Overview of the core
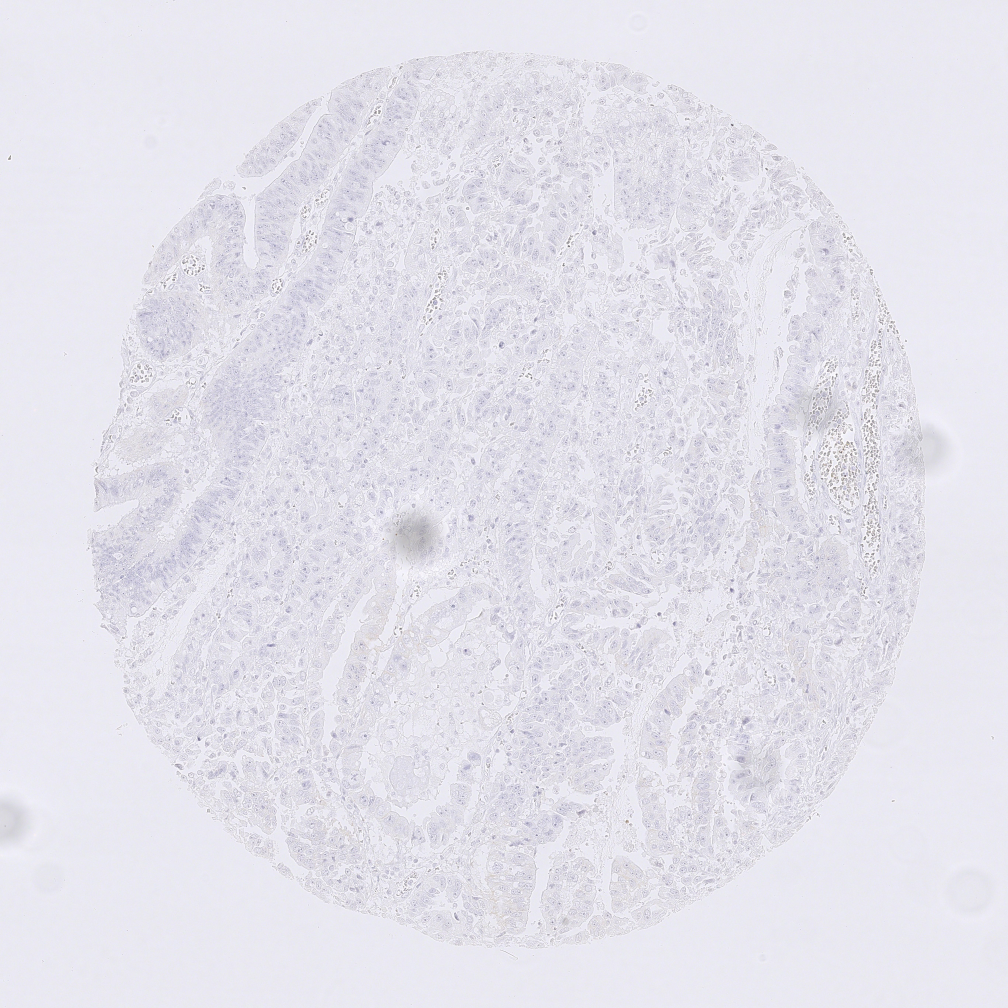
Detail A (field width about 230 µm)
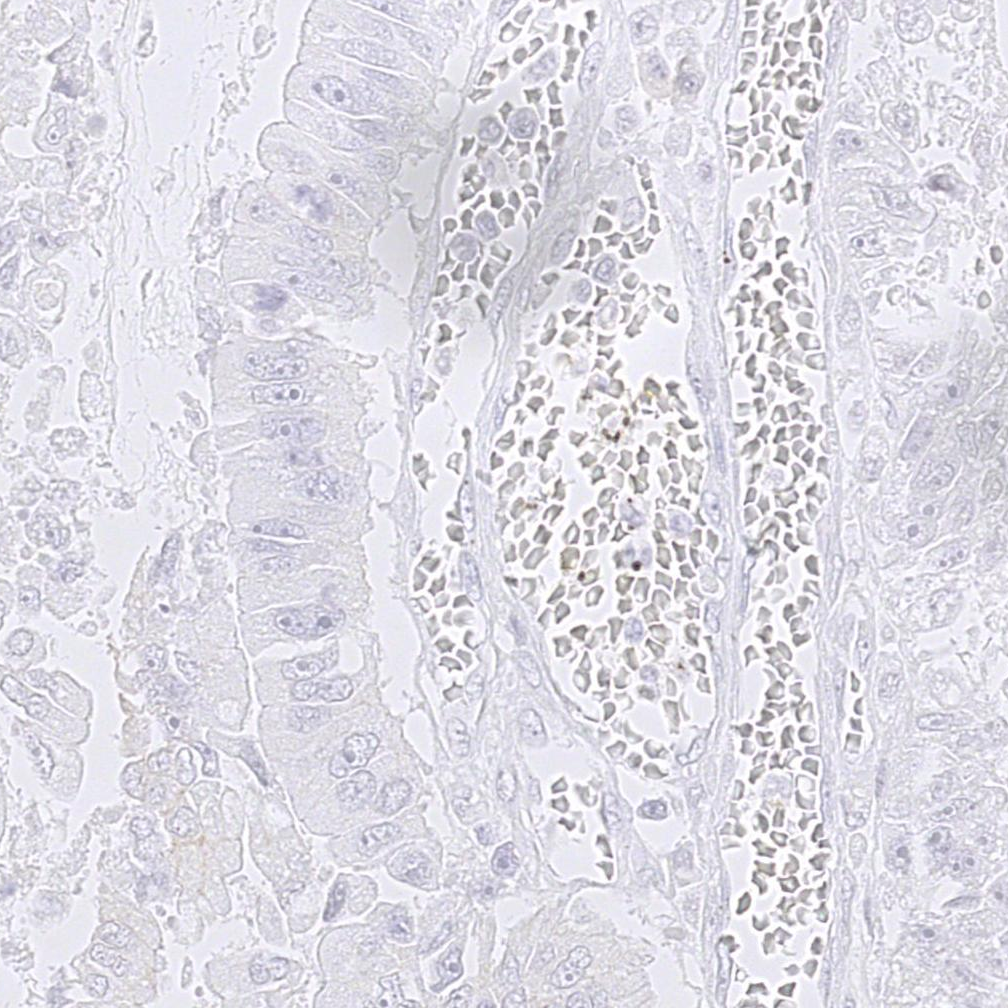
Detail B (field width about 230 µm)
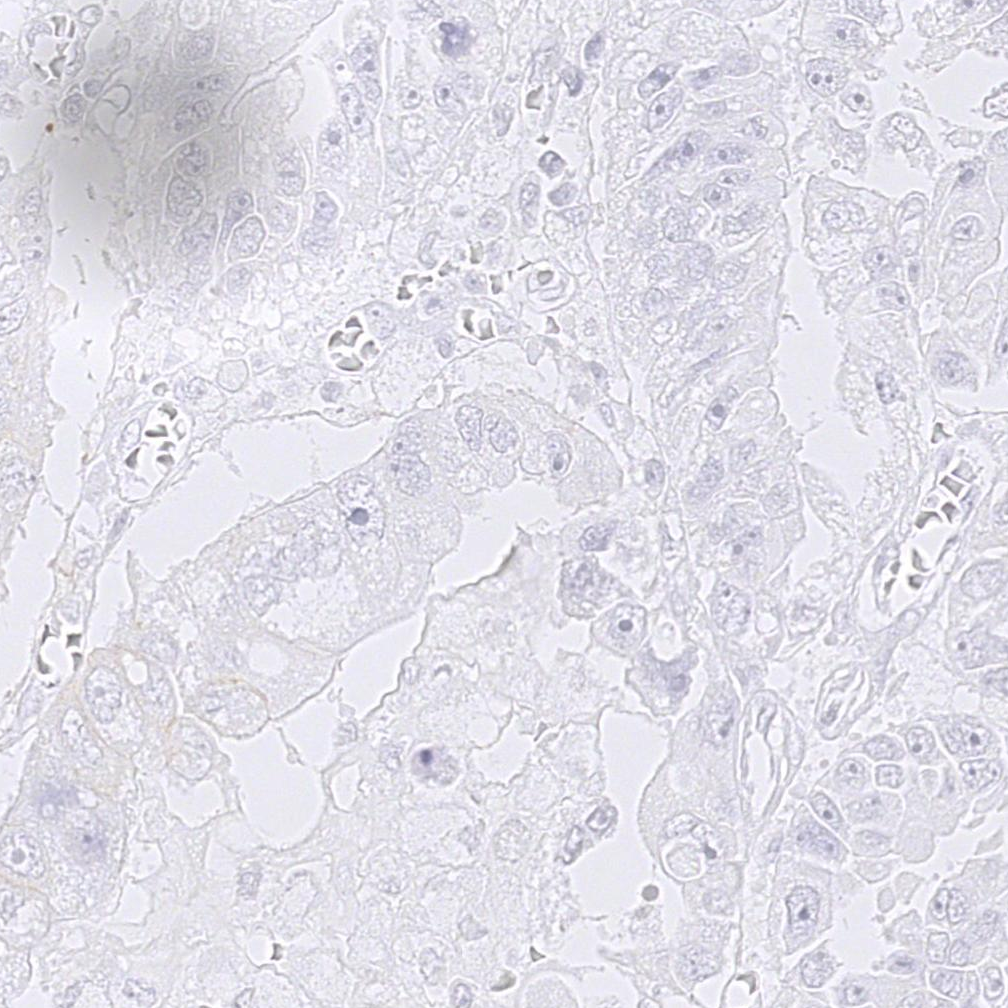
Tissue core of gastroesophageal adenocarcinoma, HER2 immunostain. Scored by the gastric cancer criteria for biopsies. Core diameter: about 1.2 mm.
IHC score: 0
Interpretation: negative